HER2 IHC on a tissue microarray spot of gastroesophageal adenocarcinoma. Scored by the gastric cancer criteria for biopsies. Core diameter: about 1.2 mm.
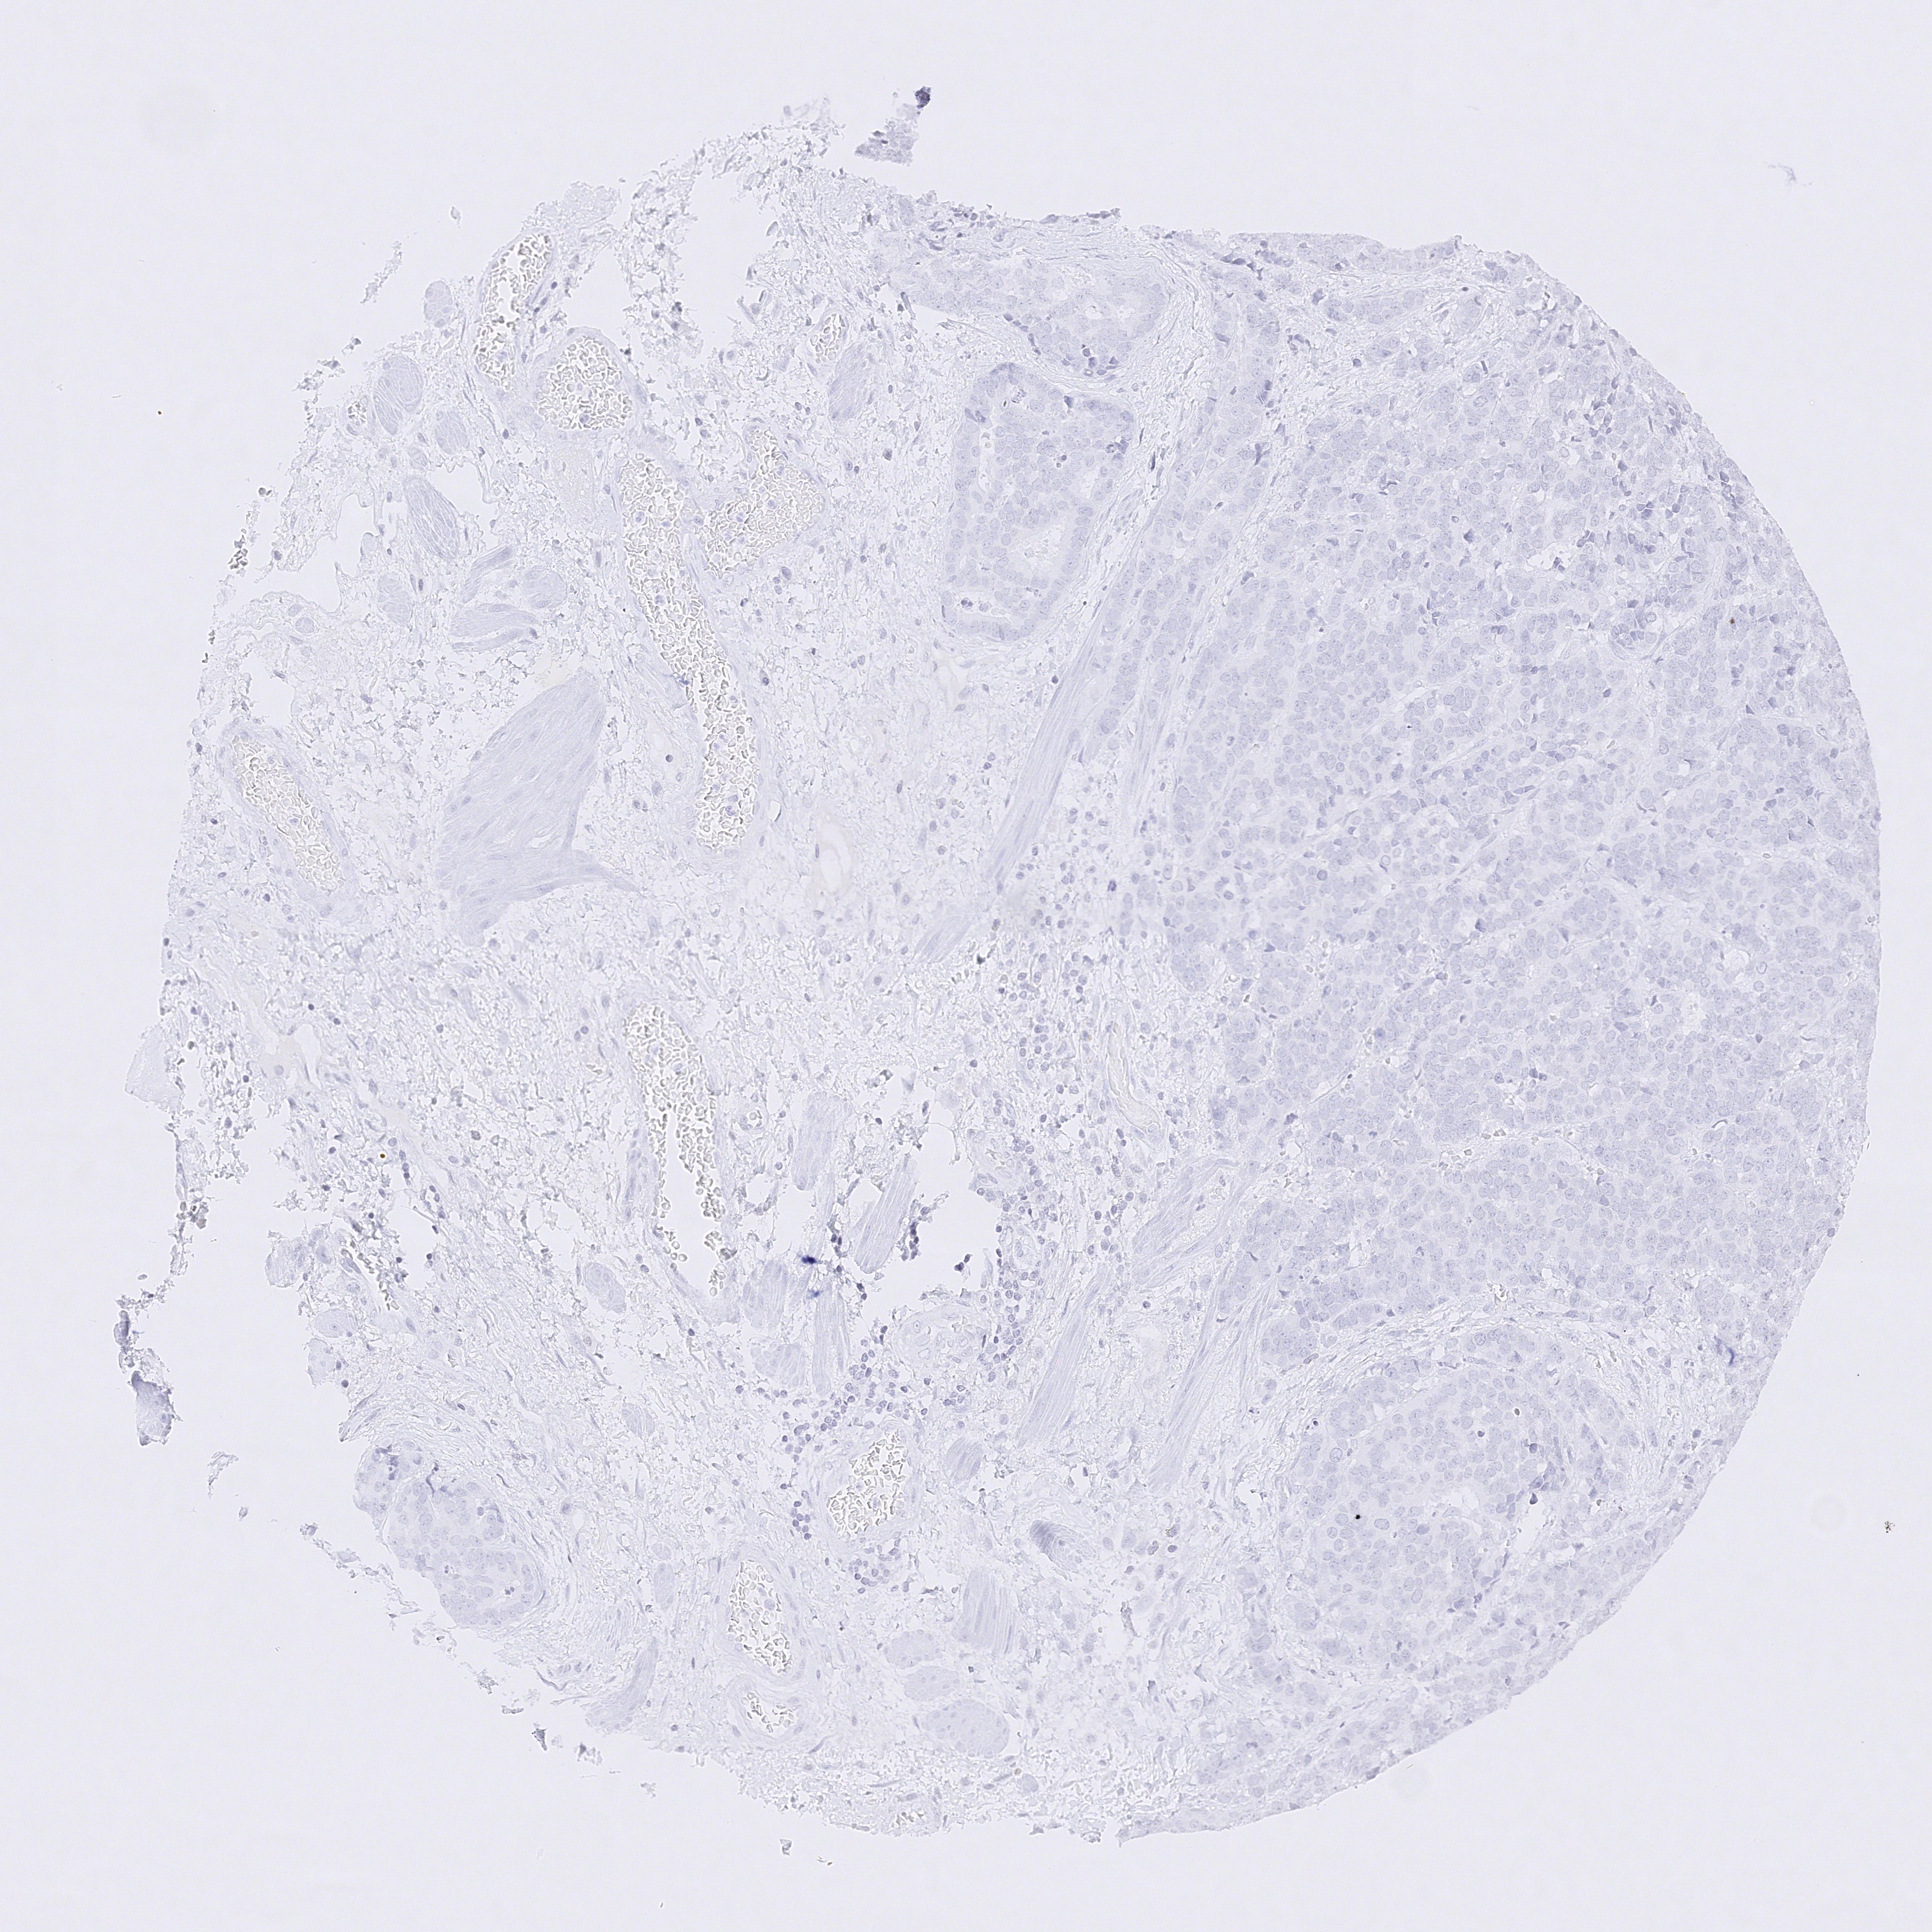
IHC score: 0, negative. This score means no membrane staining, or staining in fewer than 5 tumor cells.